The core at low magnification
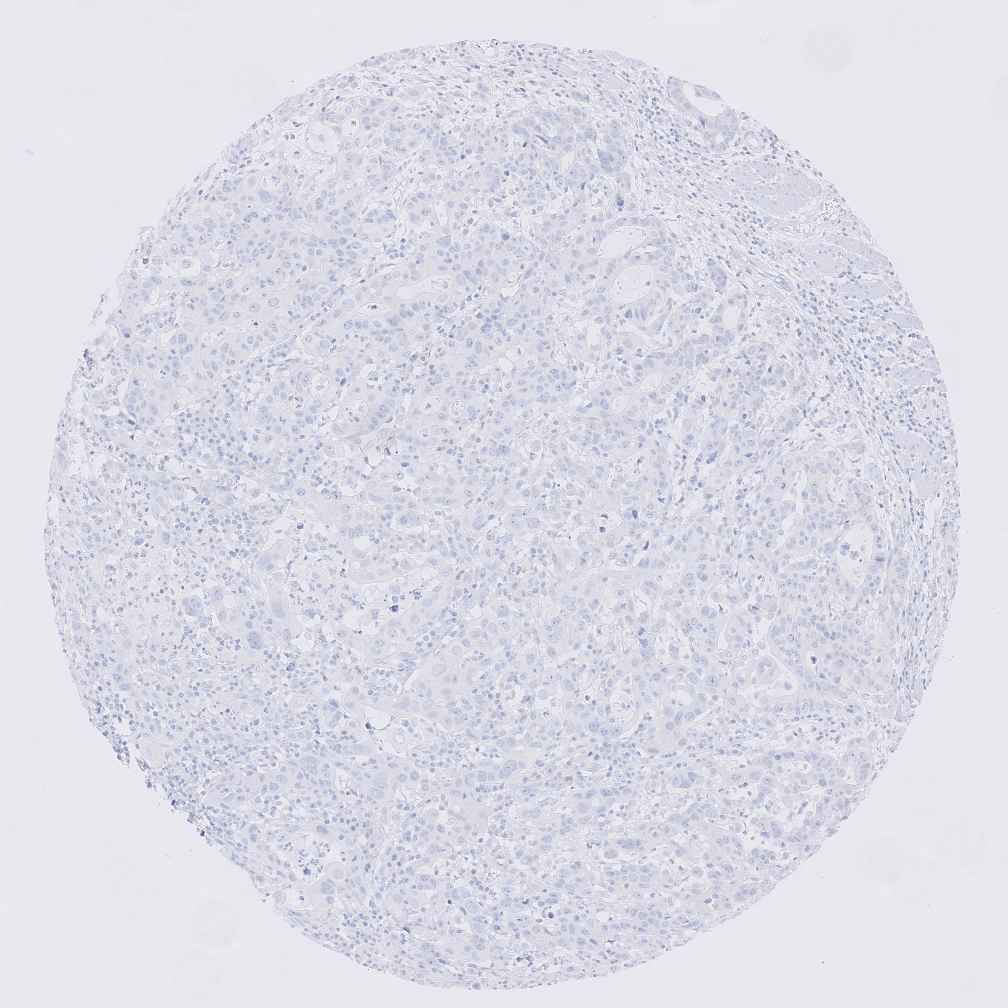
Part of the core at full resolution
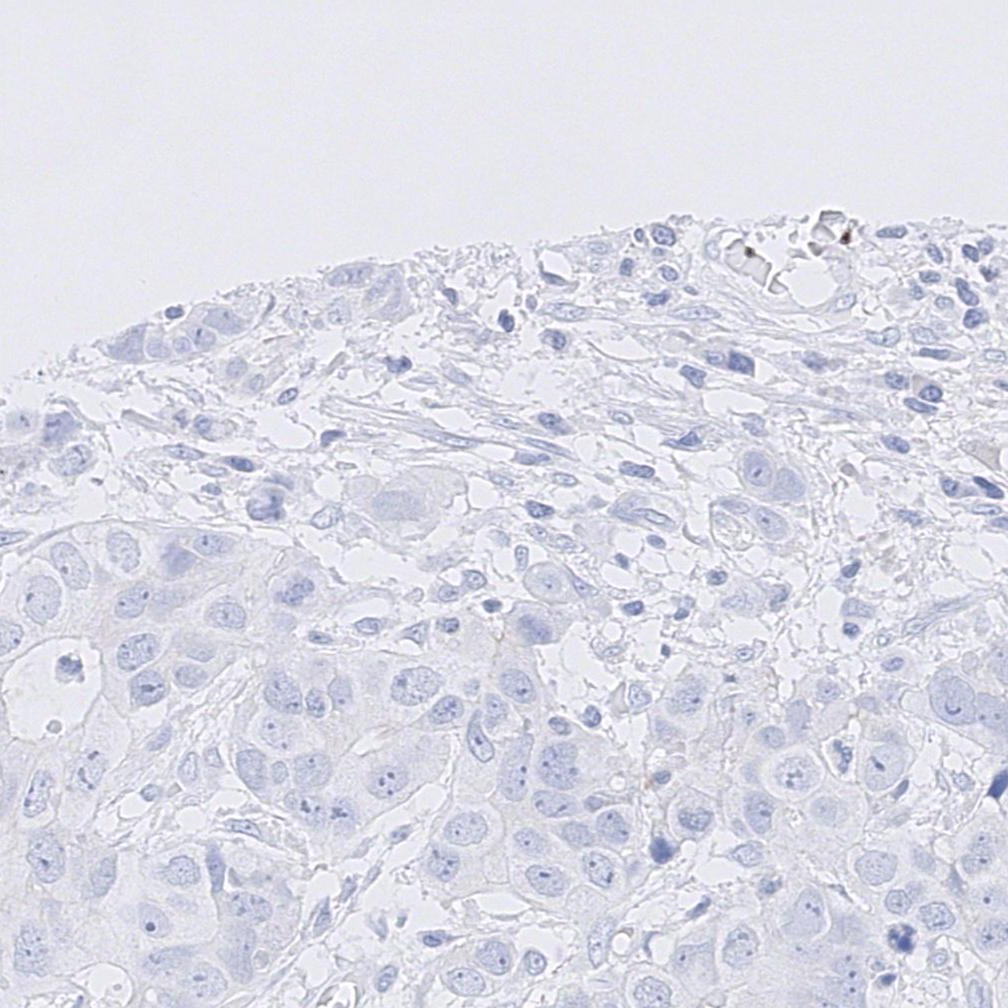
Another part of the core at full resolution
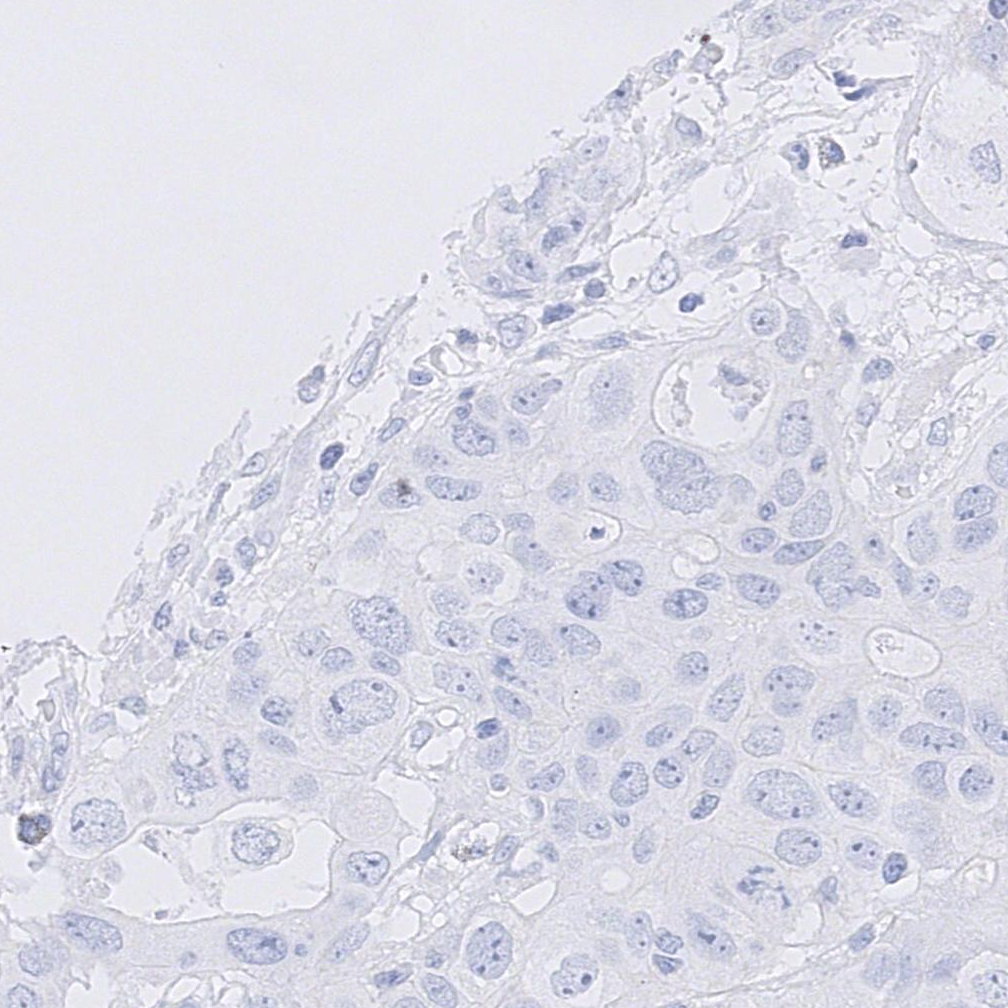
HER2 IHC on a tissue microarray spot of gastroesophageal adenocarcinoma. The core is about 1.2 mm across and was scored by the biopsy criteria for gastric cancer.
HER2 status: negative